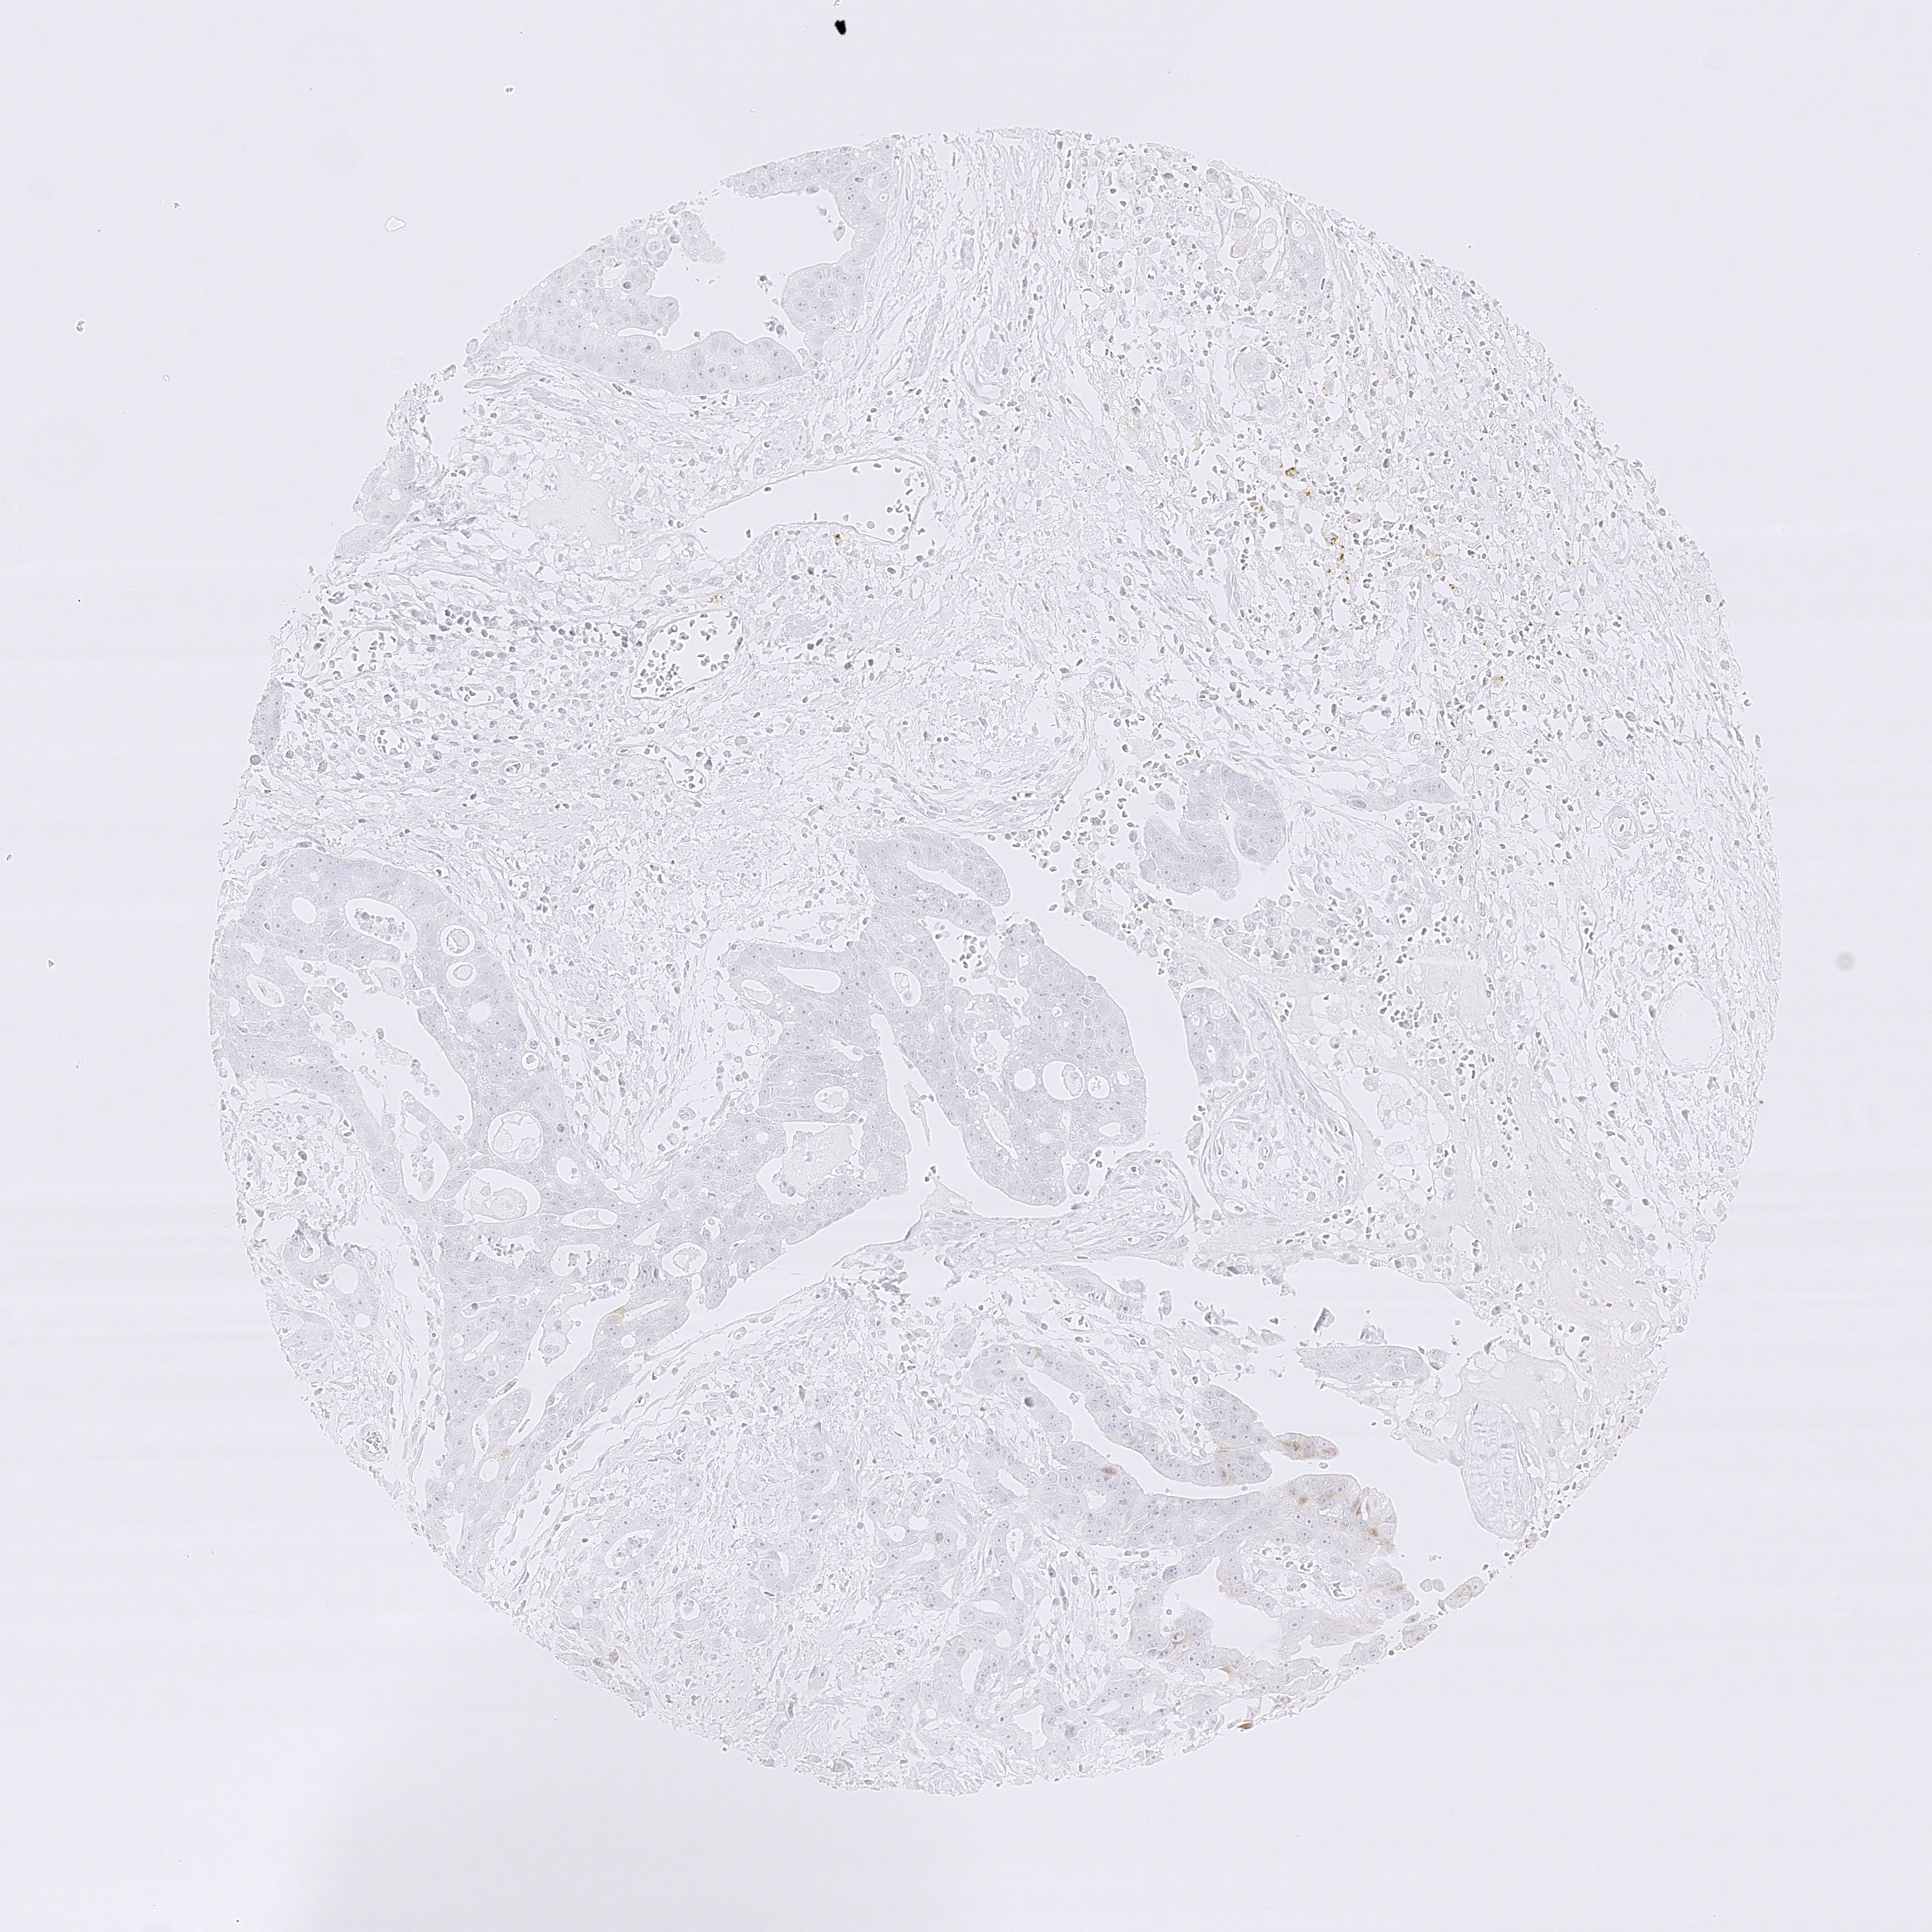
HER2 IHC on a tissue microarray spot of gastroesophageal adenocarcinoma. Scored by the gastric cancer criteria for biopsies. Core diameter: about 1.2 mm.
HER2 IHC score: 0
Interpretation: negative